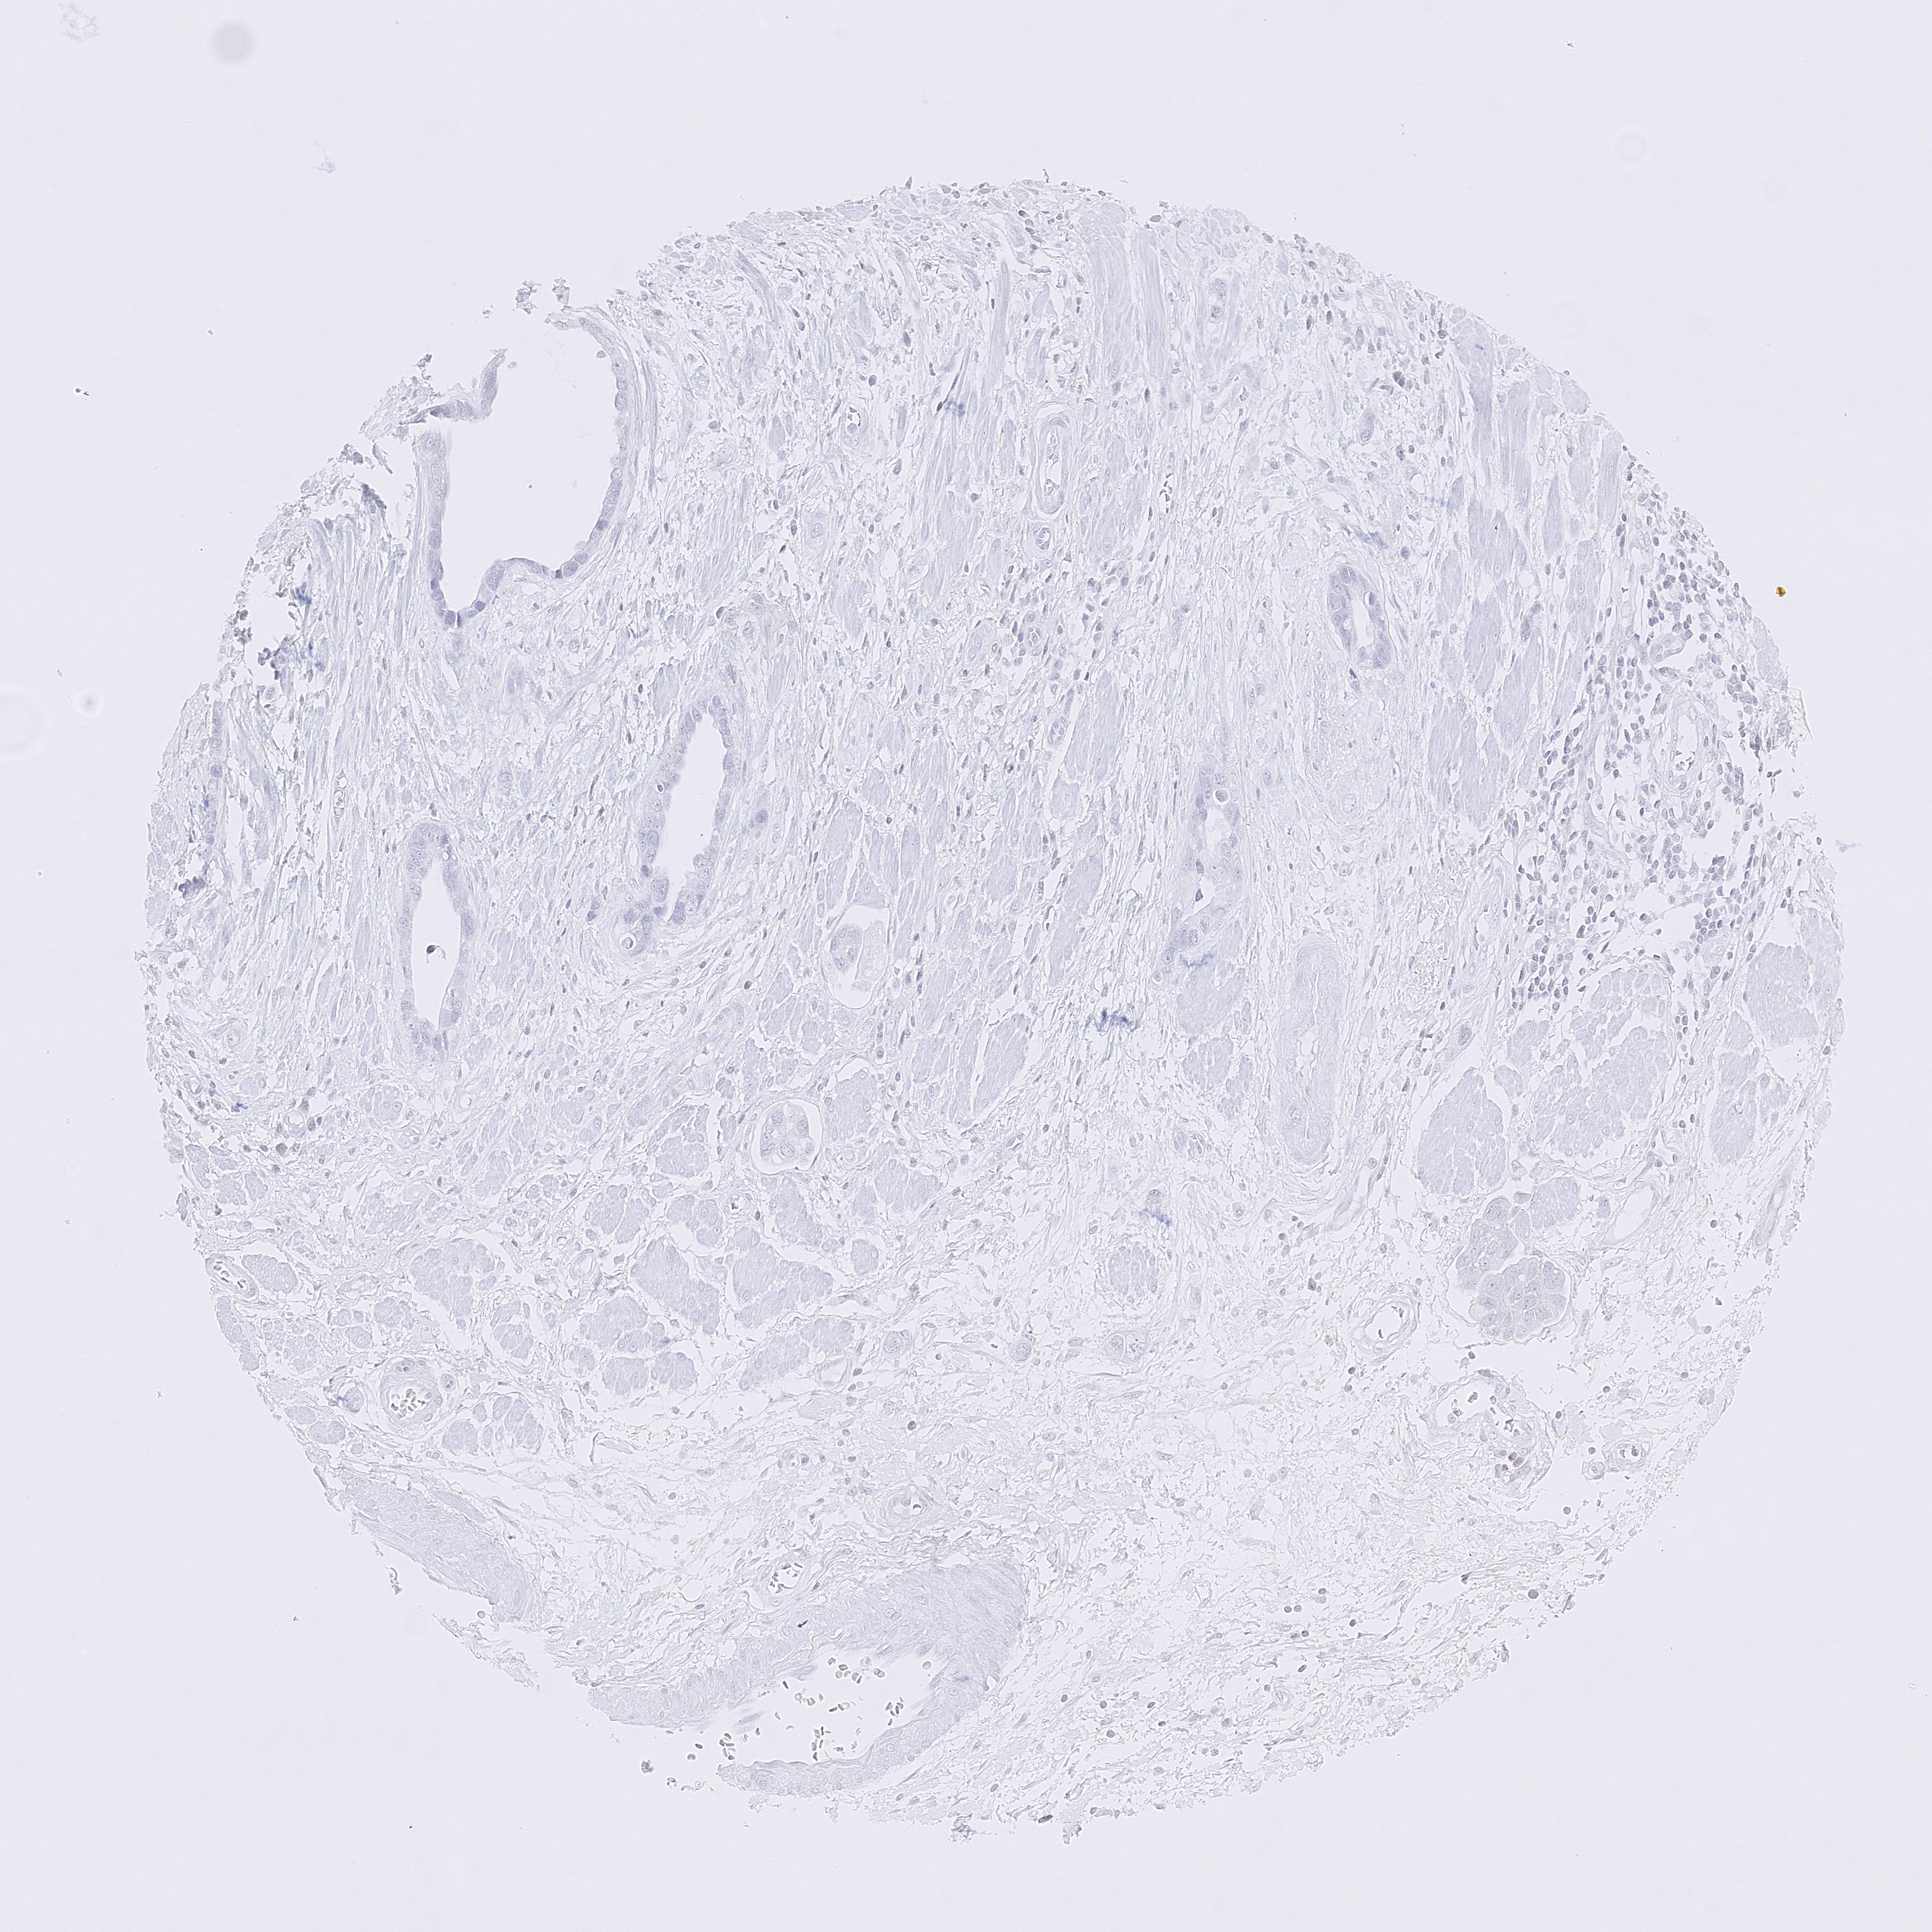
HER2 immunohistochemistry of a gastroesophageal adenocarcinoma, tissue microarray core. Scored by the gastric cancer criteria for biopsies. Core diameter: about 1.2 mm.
Score 0, which is negative.